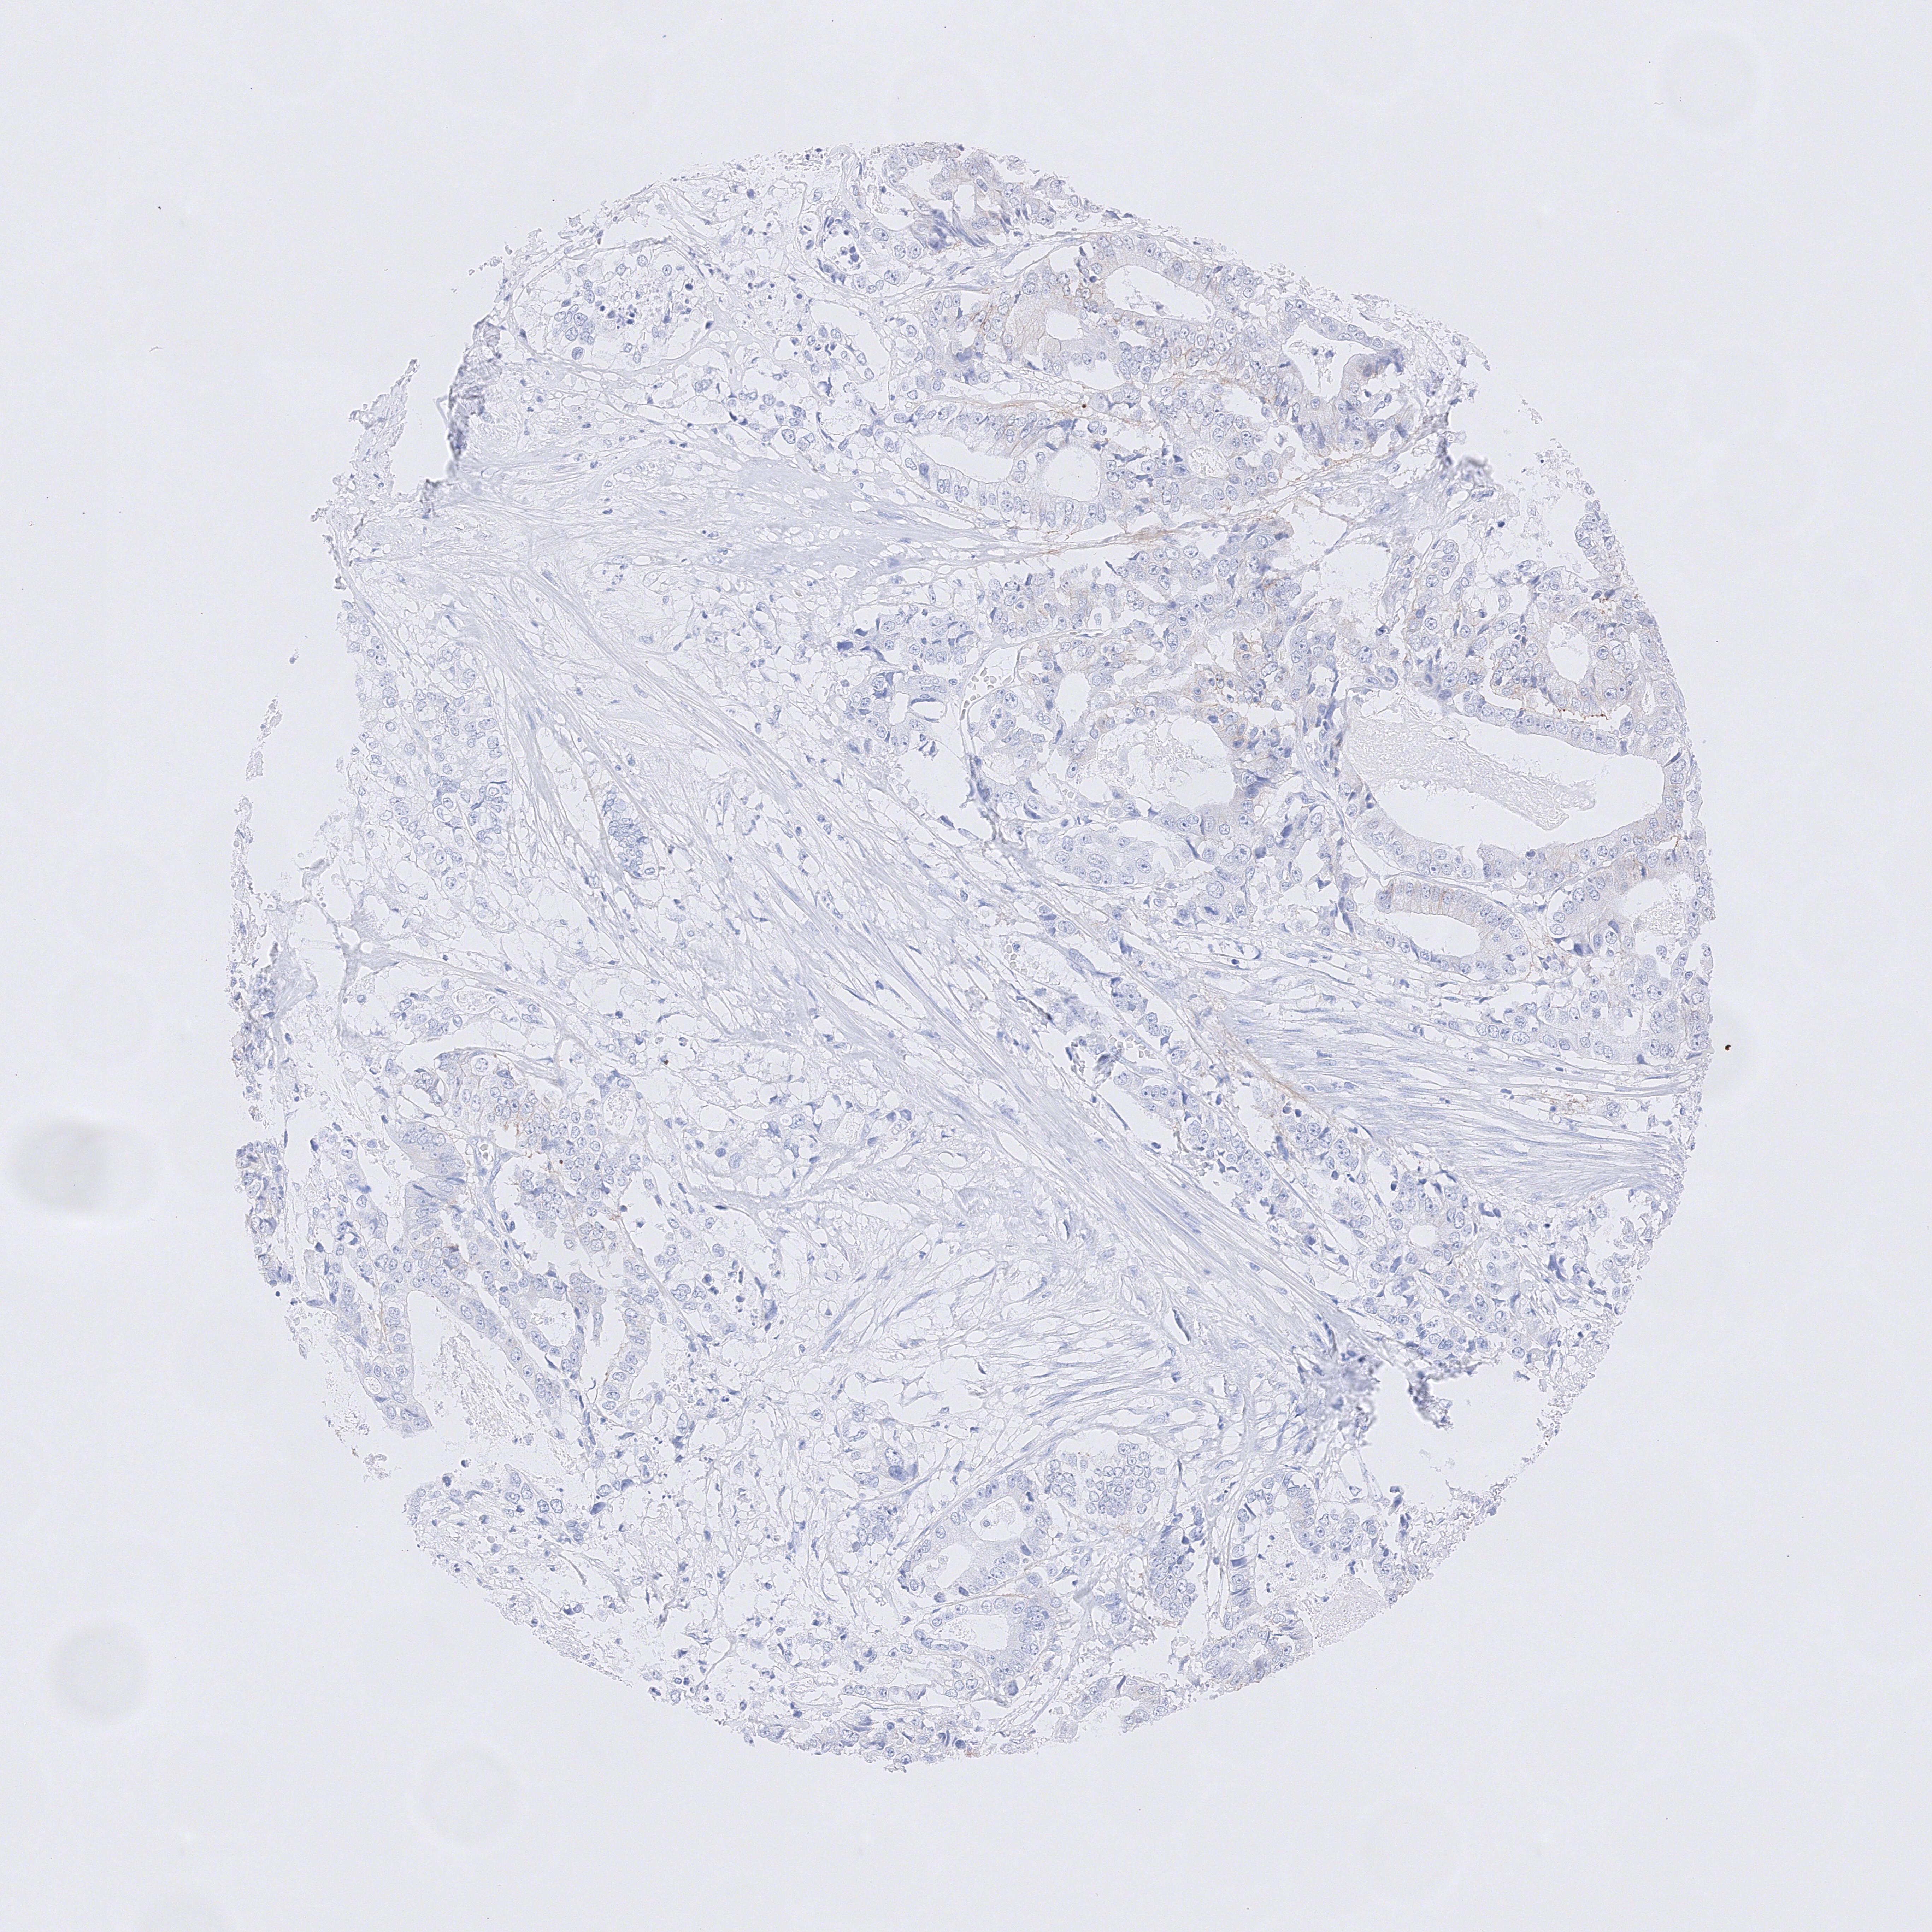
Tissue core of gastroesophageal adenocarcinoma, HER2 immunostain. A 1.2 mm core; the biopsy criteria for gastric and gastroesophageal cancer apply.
The core is HER2-negative.